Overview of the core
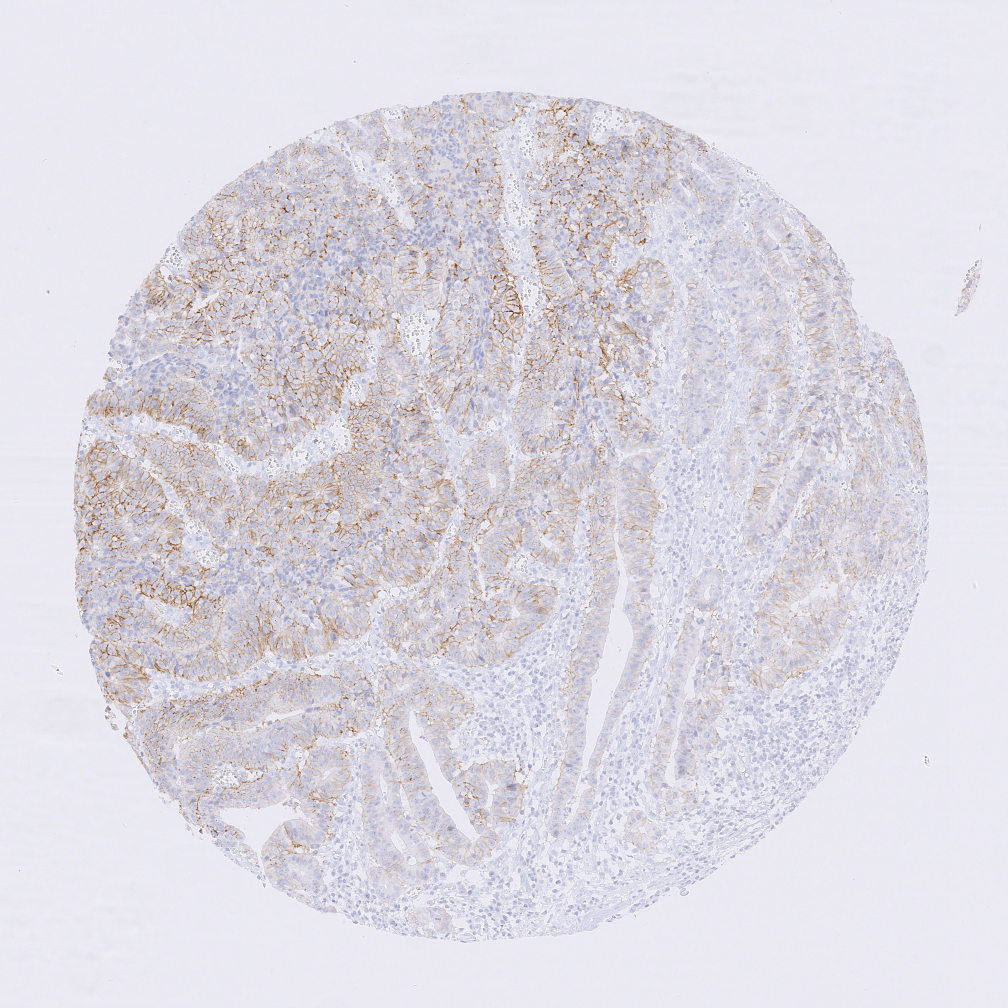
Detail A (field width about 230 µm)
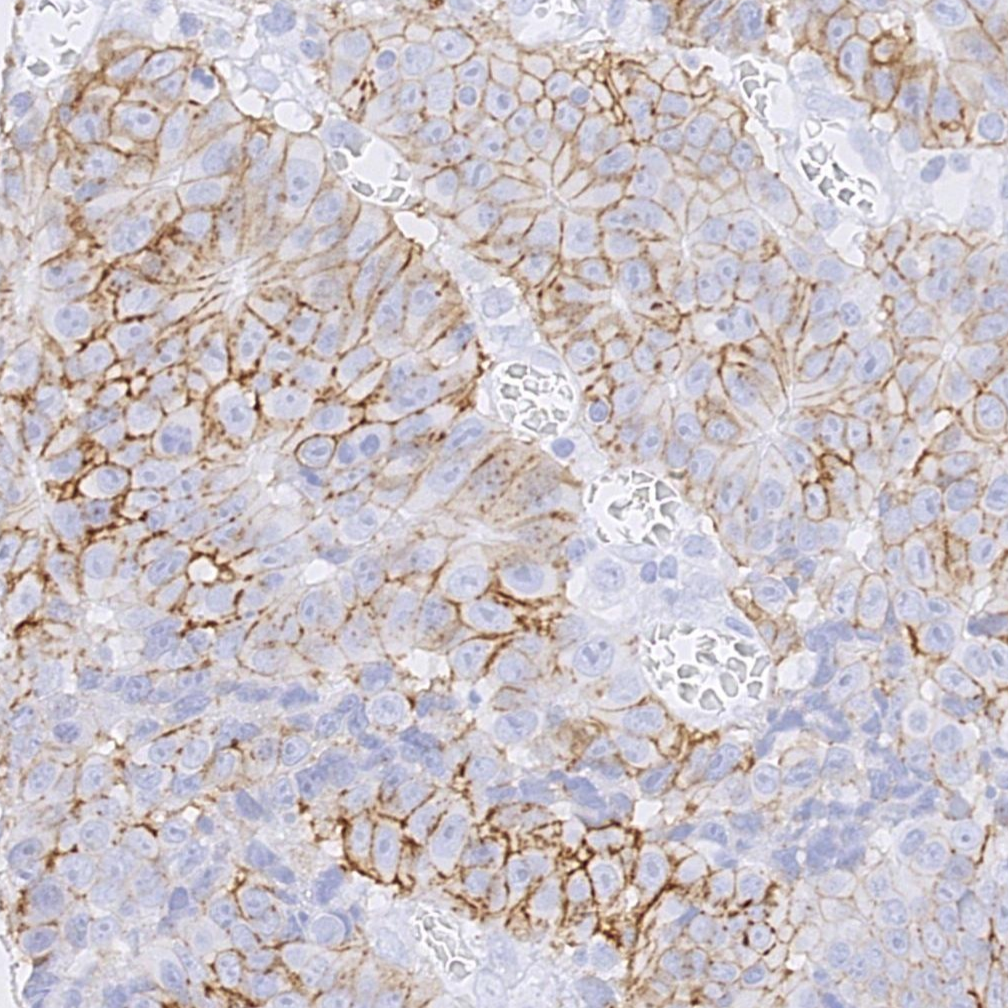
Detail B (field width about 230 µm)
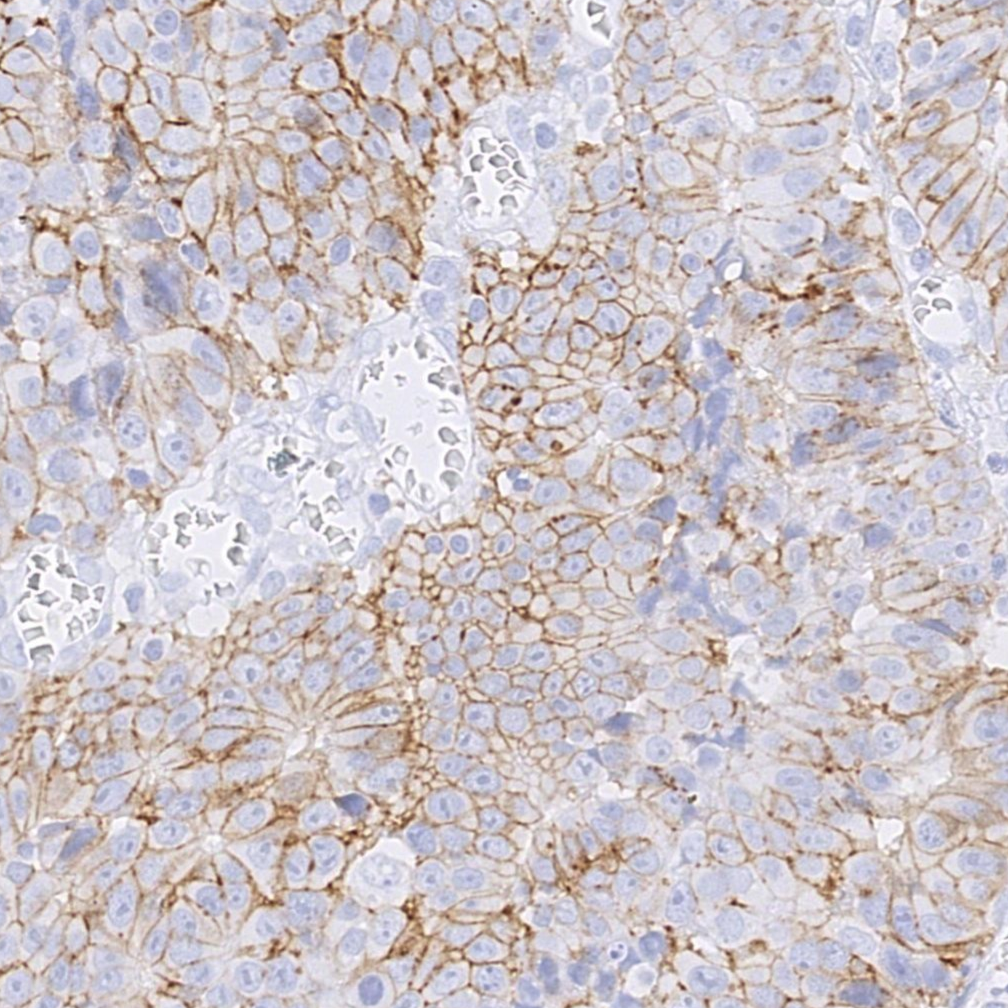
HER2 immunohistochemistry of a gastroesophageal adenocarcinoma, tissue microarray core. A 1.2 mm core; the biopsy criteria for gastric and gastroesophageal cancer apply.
HER2 IHC score: 2+
Interpretation: equivocal. In situ hybridization is needed.
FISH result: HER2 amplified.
The final HER2 status is positive.